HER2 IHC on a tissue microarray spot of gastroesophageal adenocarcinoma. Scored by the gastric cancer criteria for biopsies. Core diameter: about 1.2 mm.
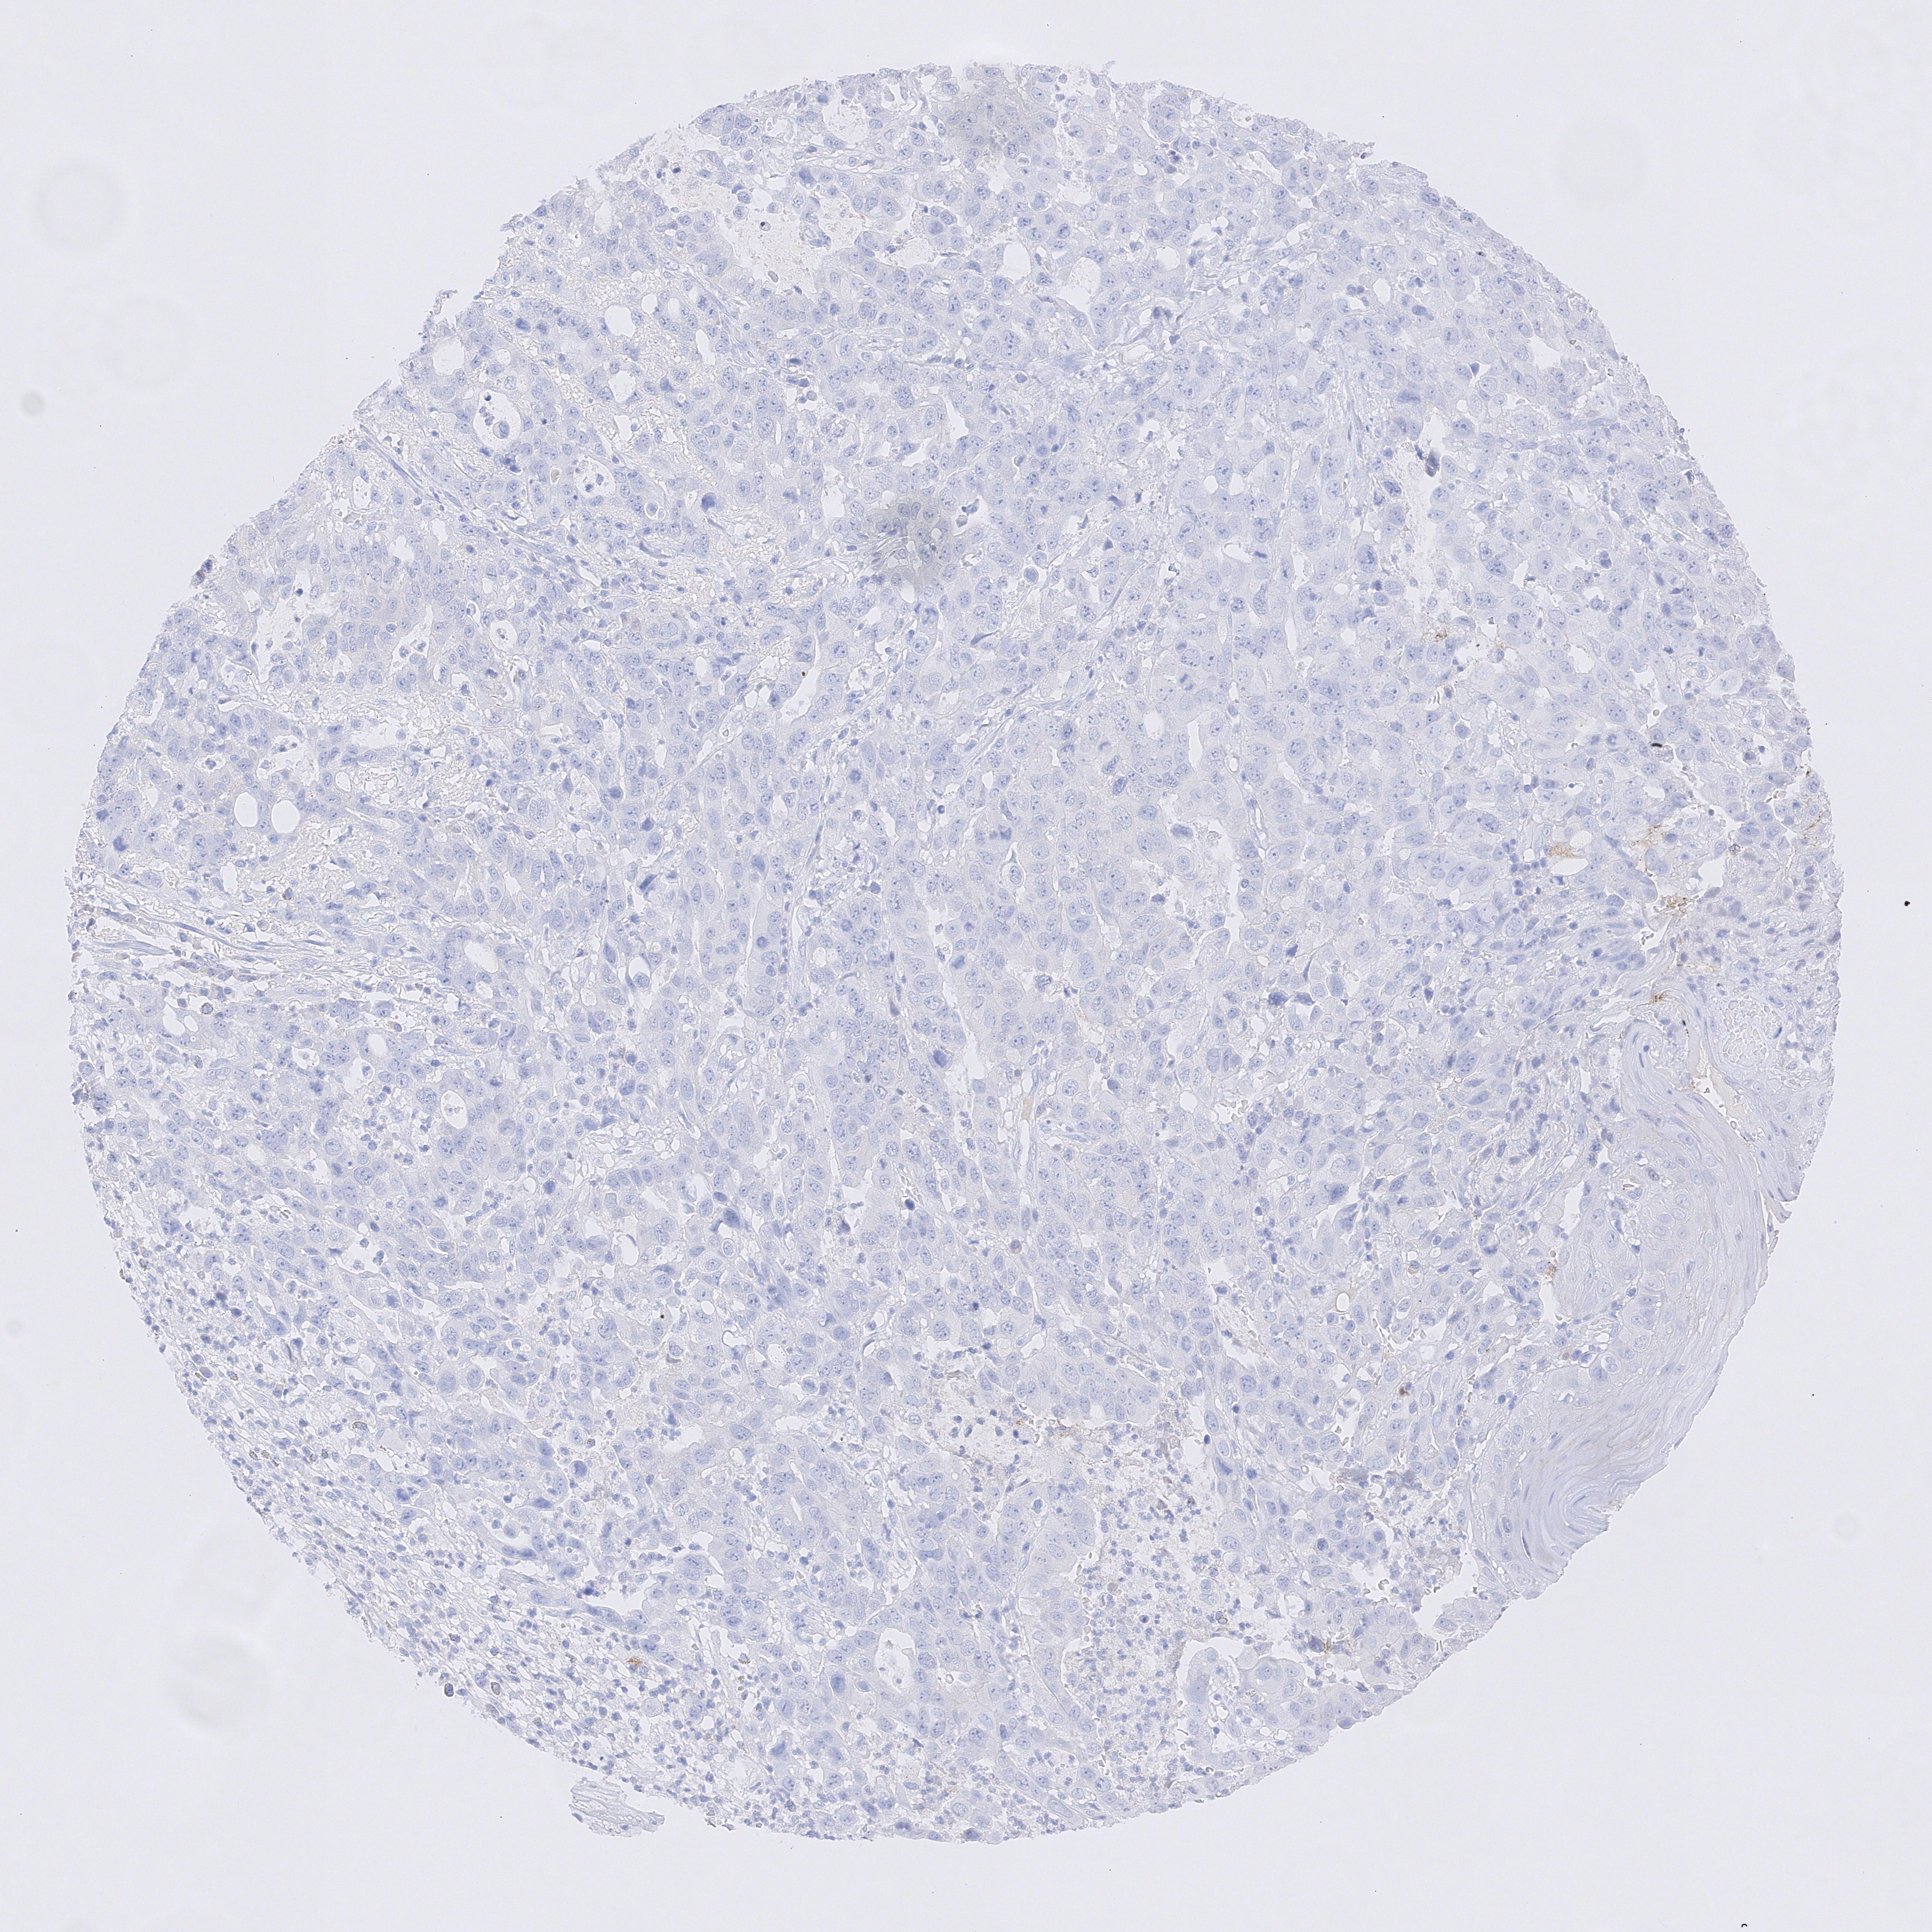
{"her2_status": "negative"}